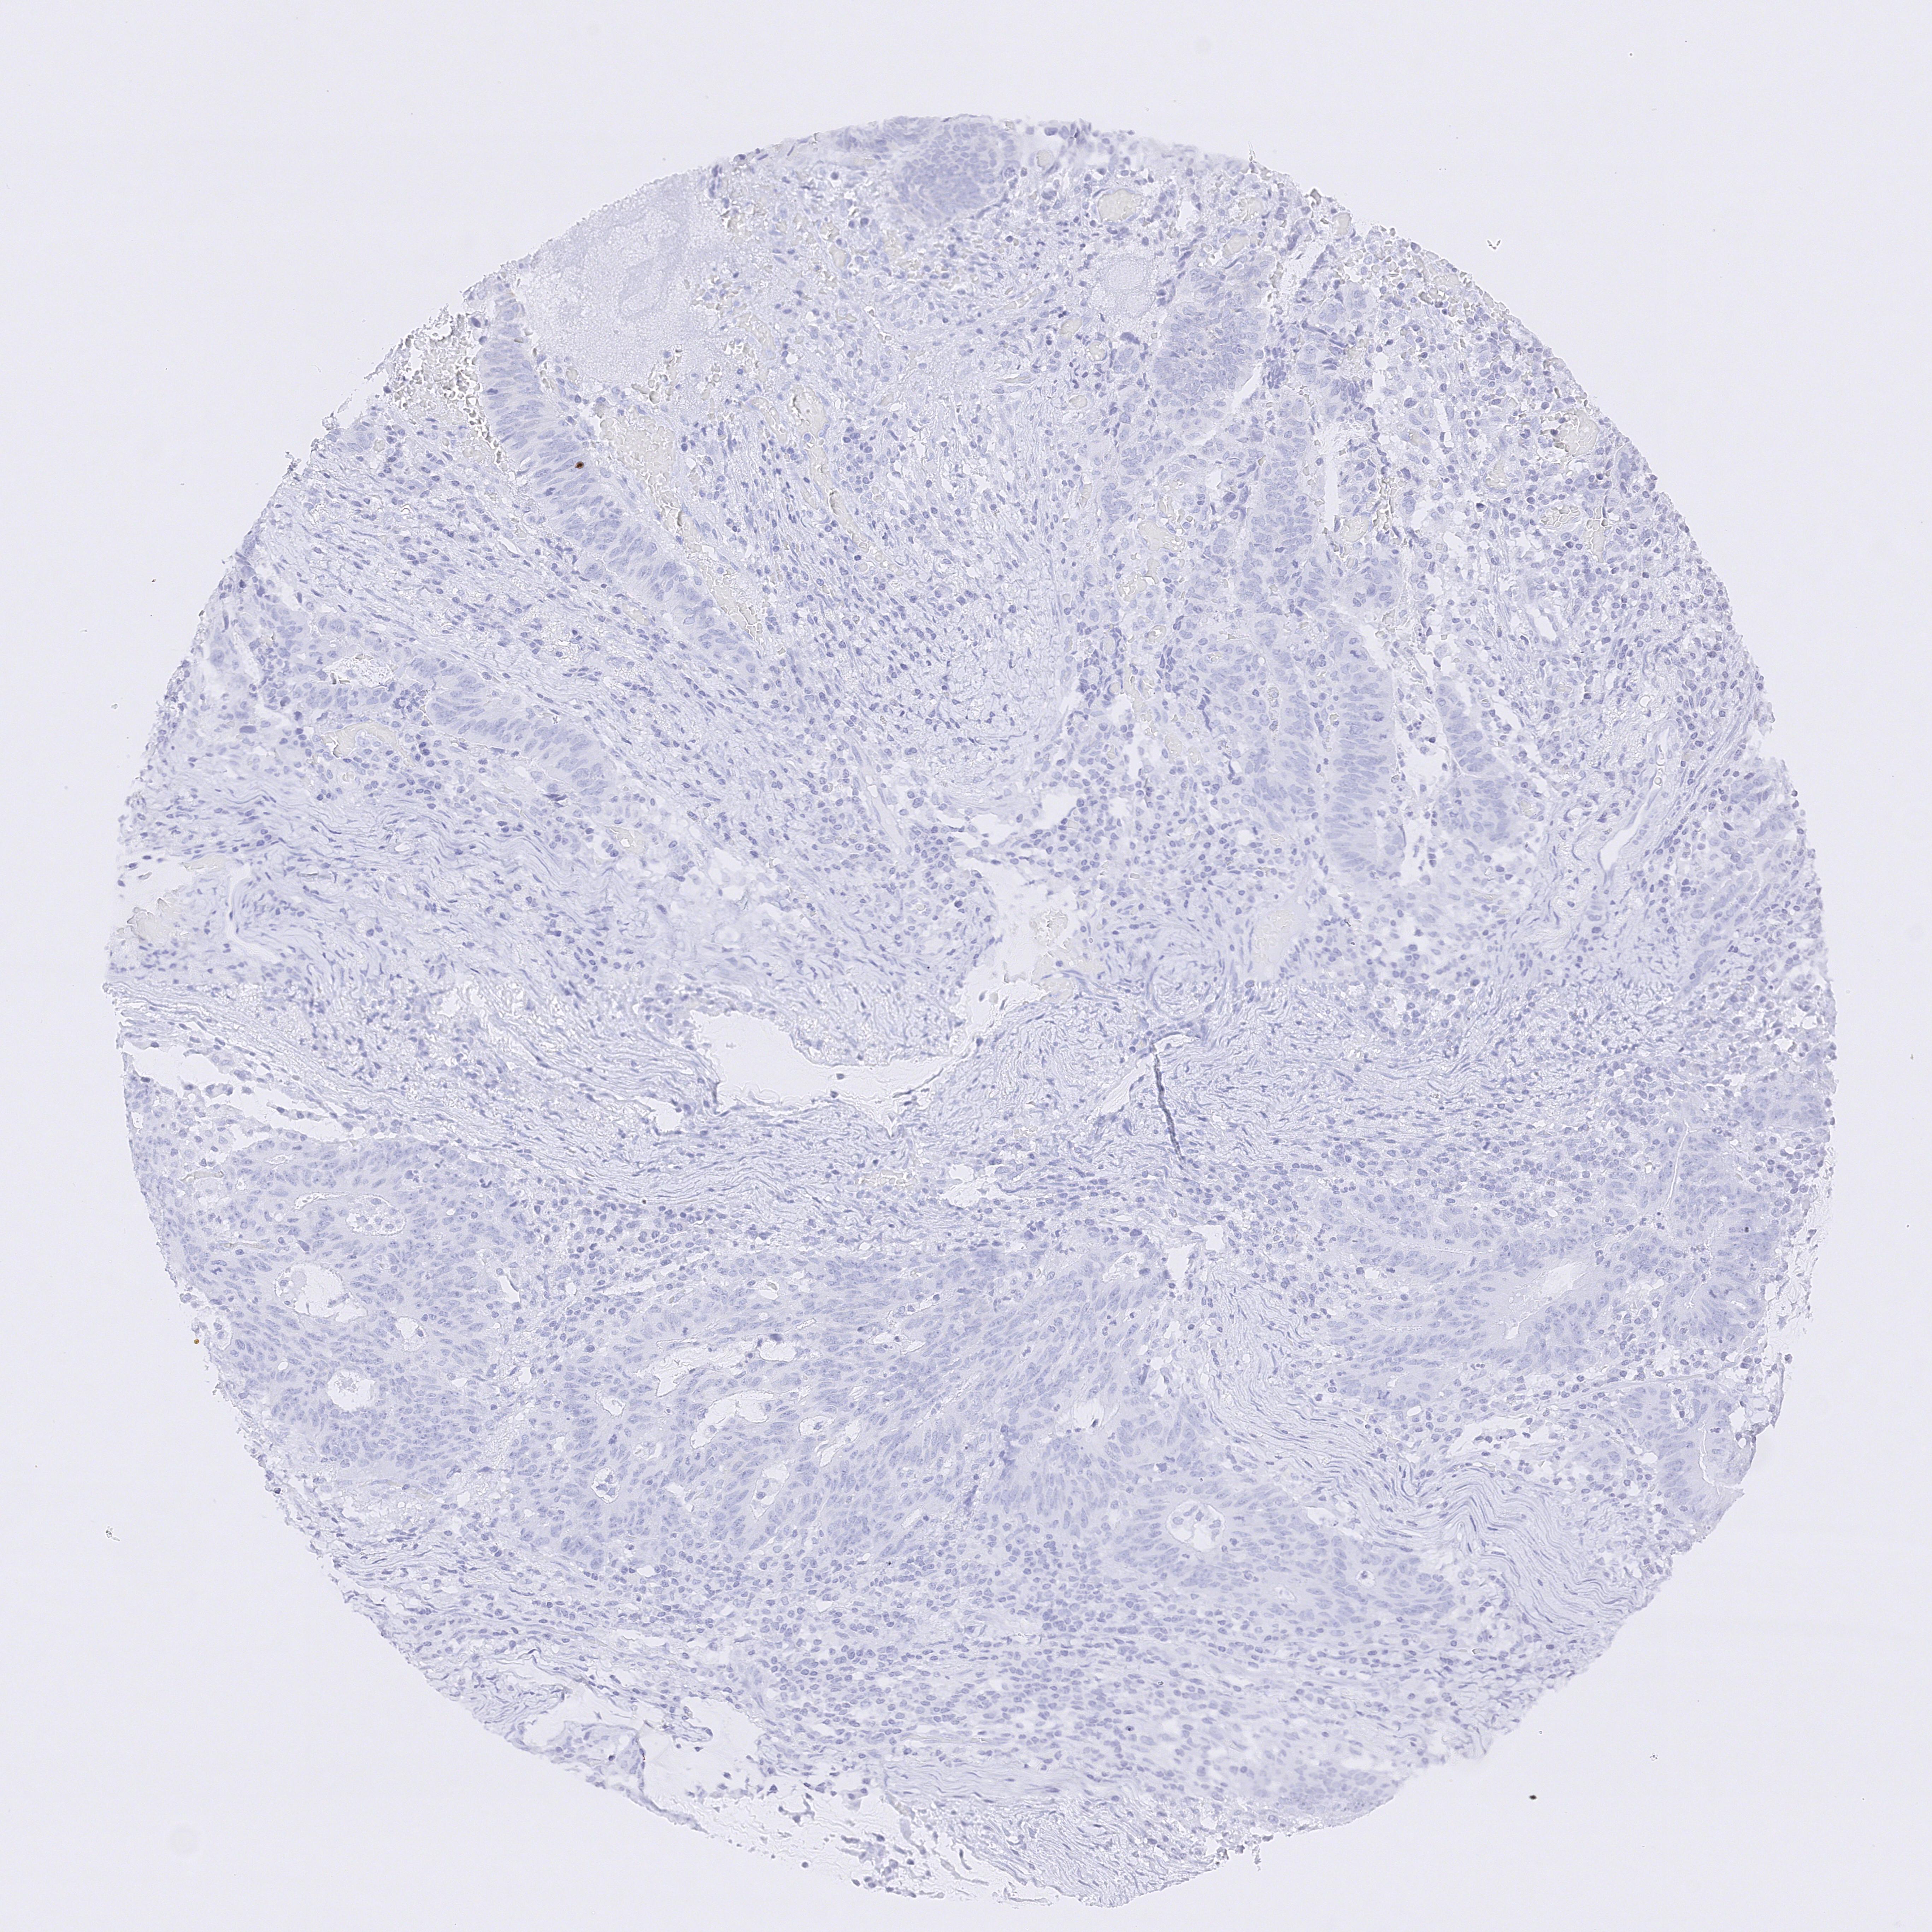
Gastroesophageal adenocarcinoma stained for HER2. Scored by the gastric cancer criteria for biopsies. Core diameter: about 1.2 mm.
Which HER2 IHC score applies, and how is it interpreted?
HER2 score 0, negative.